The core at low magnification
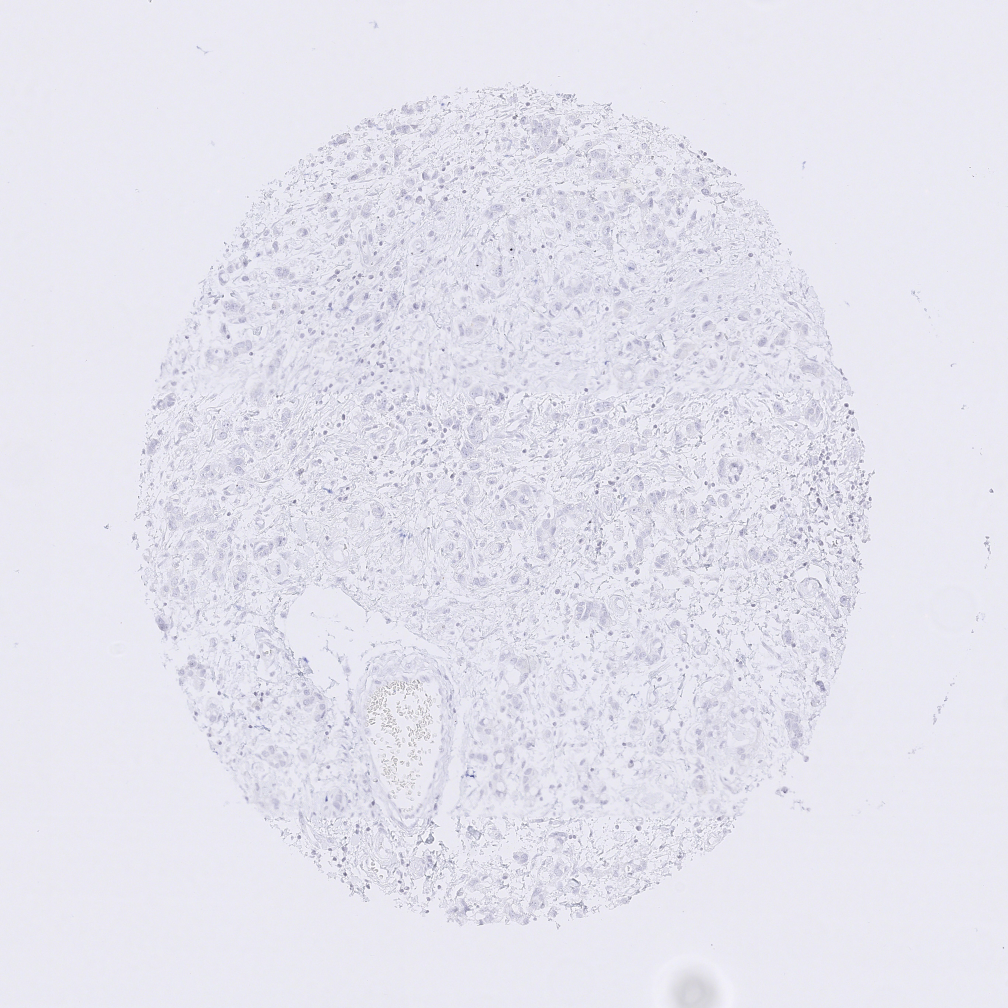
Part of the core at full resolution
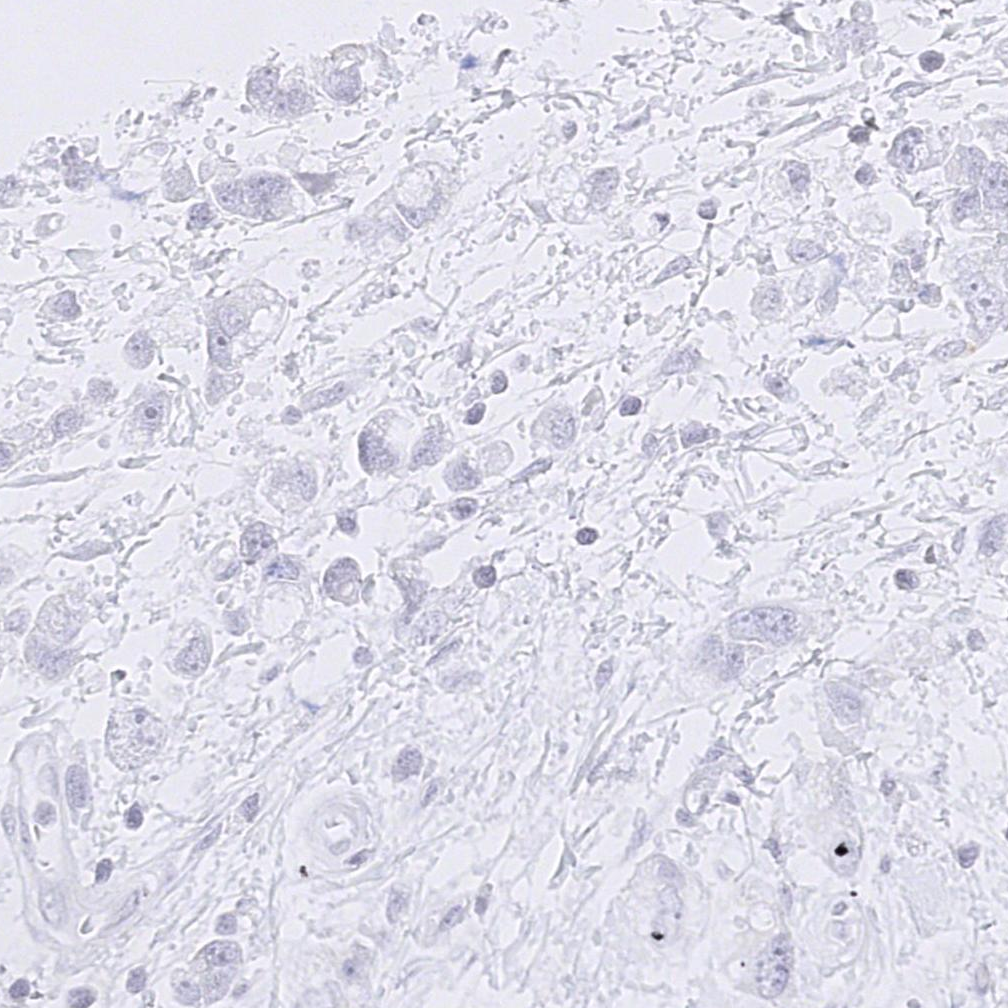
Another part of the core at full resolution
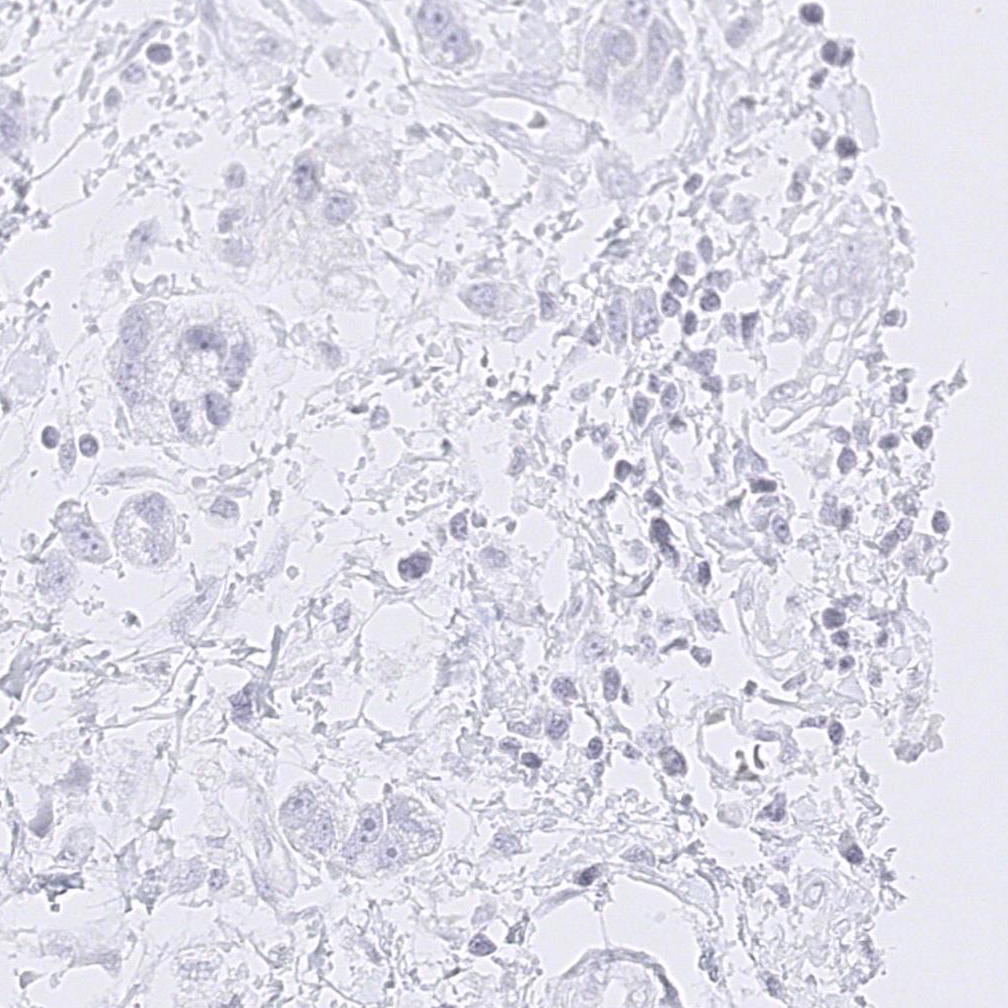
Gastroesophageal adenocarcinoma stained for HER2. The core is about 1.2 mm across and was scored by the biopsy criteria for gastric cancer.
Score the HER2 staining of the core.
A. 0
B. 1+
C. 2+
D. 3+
A. 0